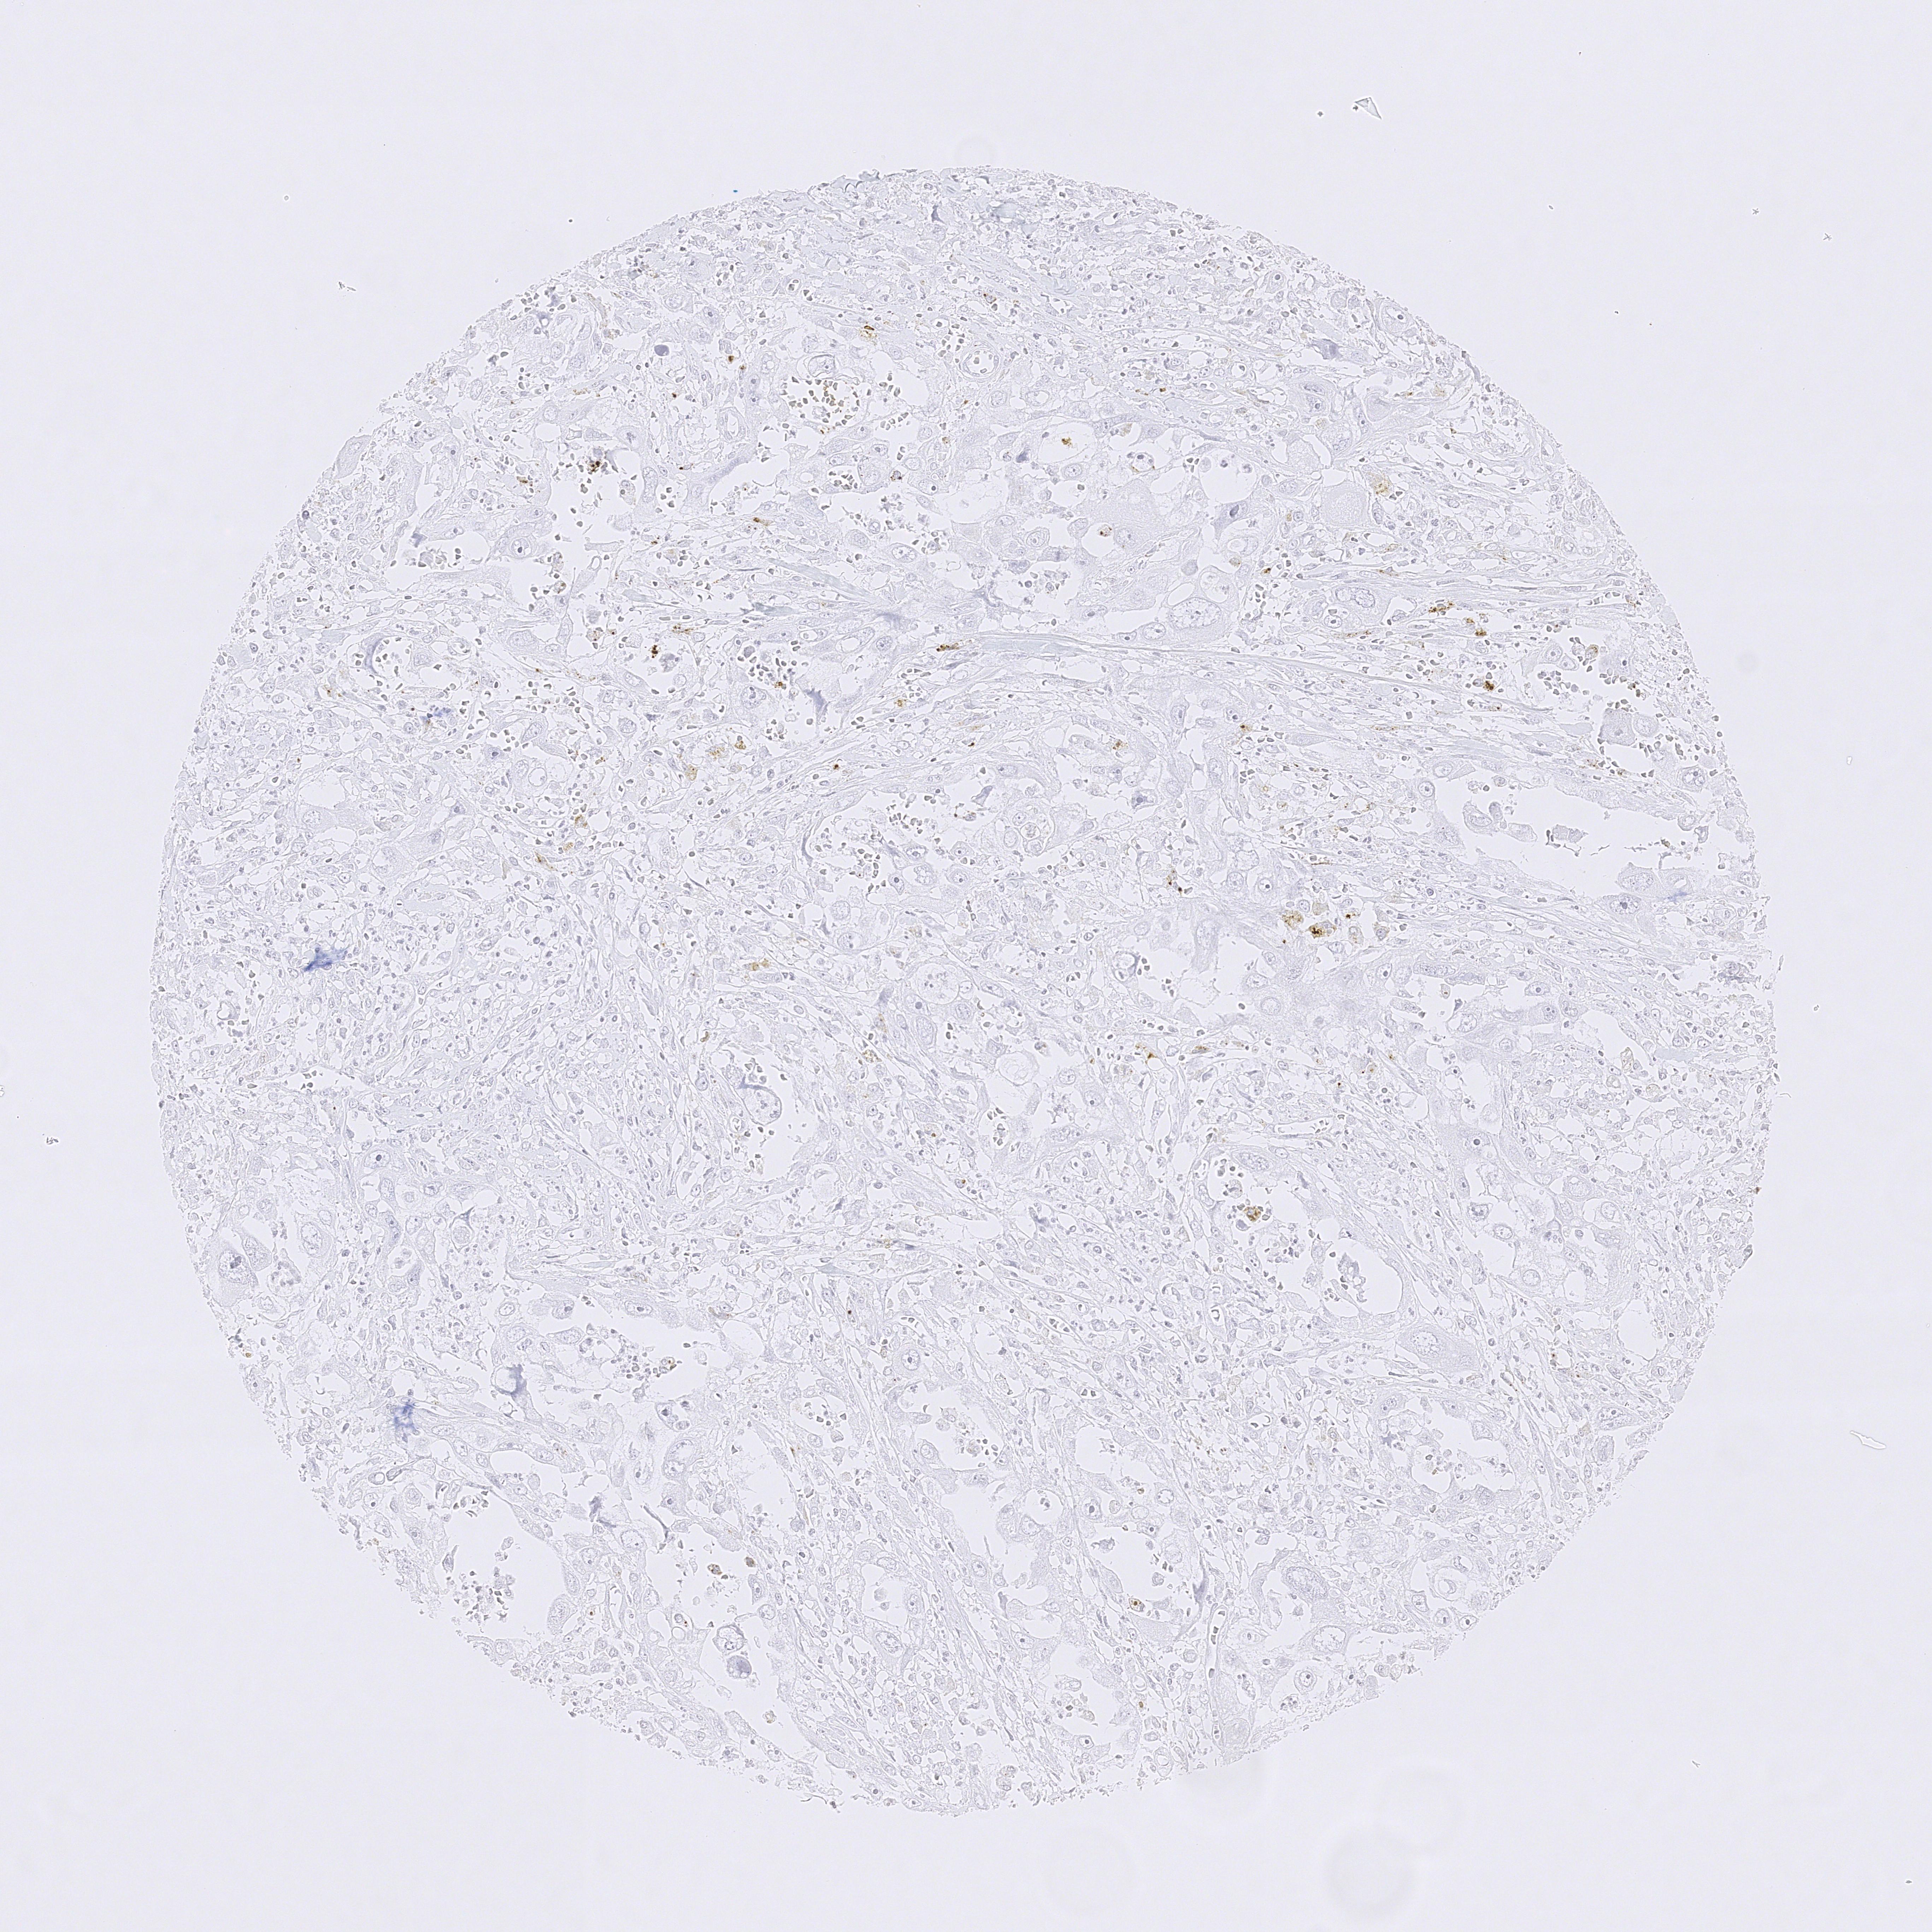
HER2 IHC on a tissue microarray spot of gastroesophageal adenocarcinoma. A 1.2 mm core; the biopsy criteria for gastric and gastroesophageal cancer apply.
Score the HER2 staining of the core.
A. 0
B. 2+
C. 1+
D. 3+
A. 0